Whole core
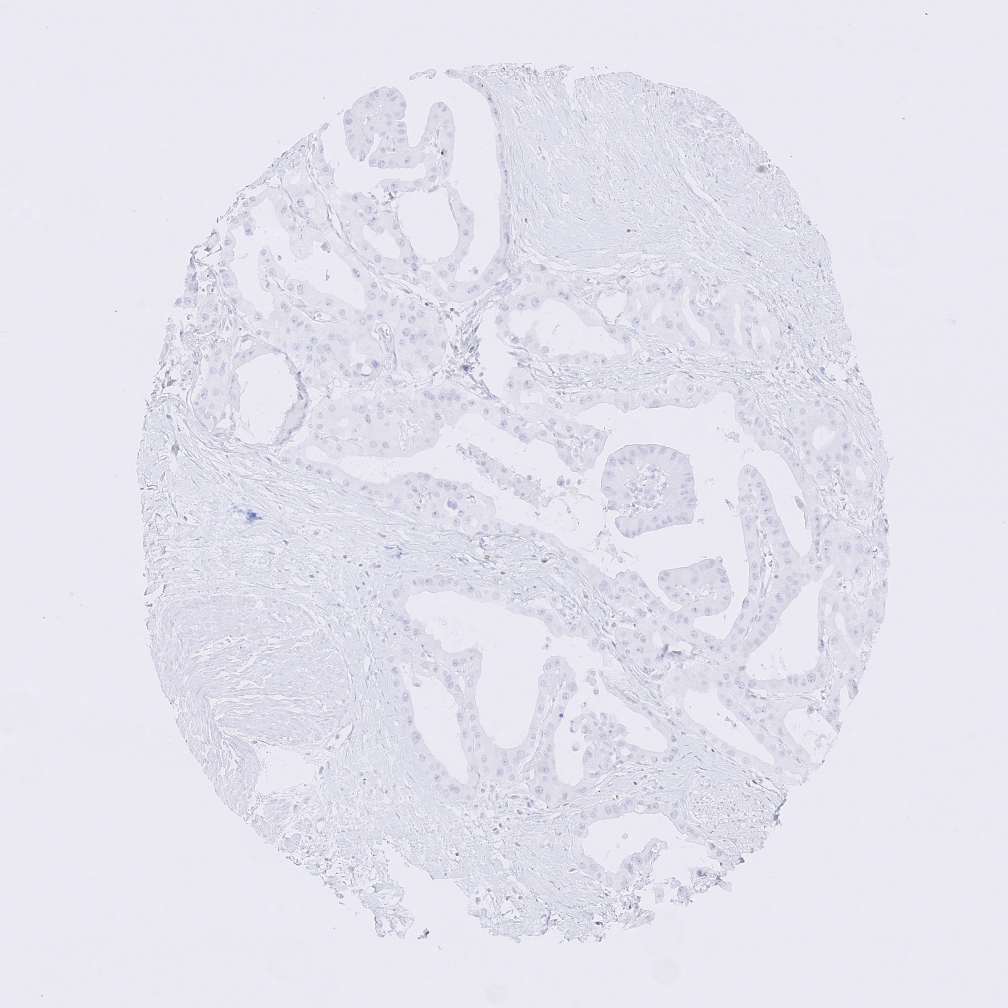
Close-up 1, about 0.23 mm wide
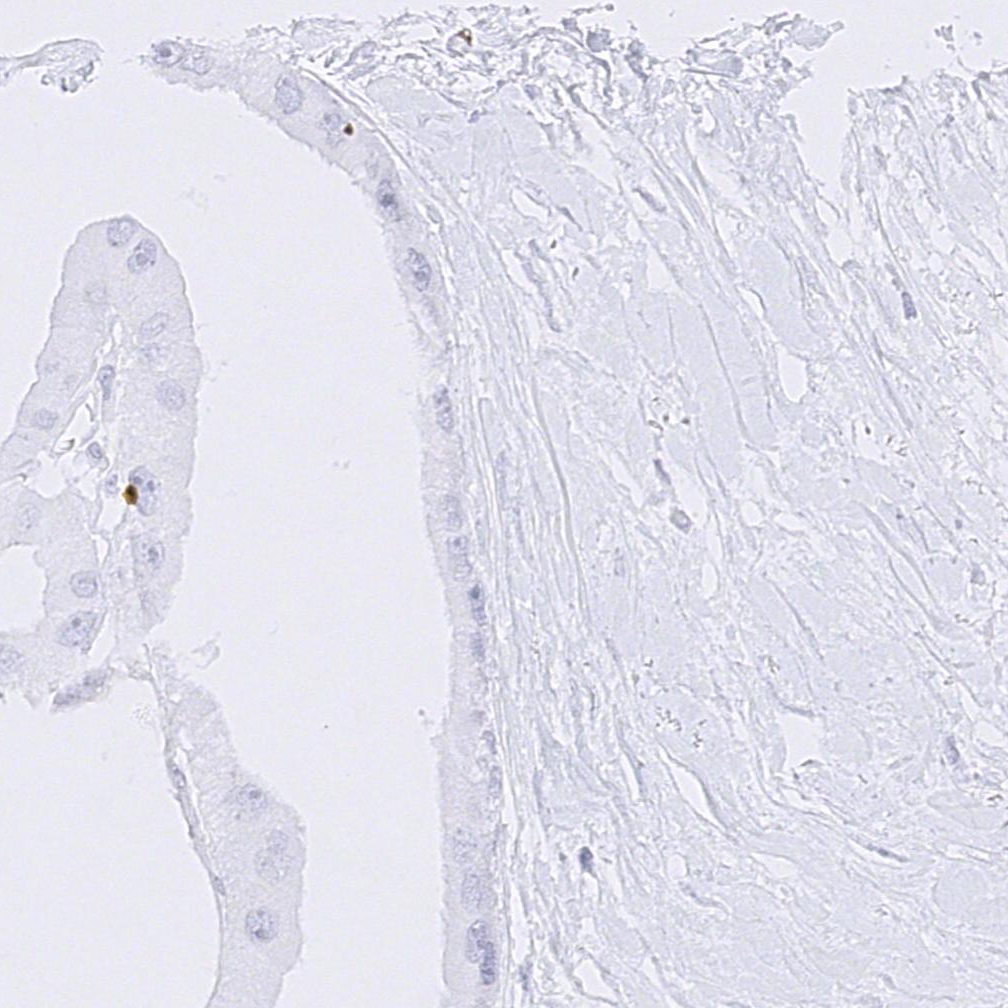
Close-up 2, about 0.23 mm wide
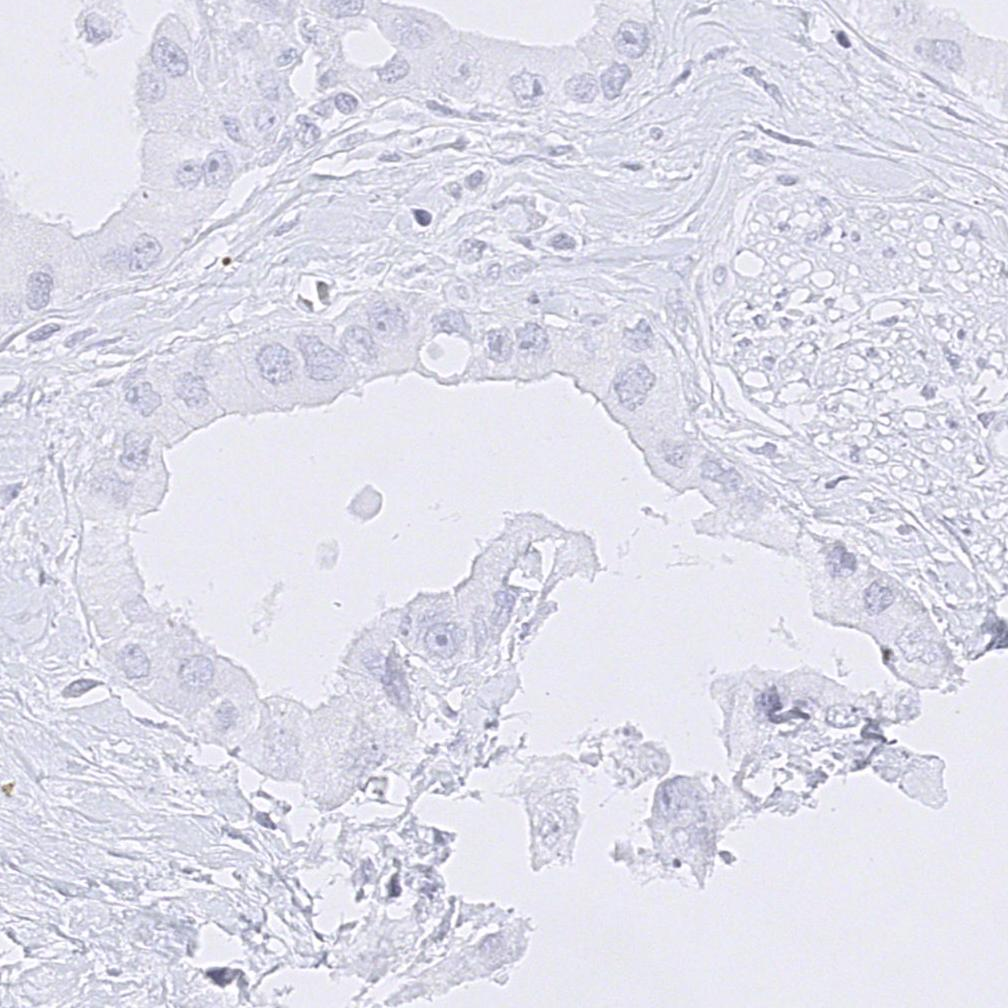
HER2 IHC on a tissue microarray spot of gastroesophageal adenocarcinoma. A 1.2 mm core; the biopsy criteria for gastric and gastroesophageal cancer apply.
IHC score: 0
Interpretation: negative